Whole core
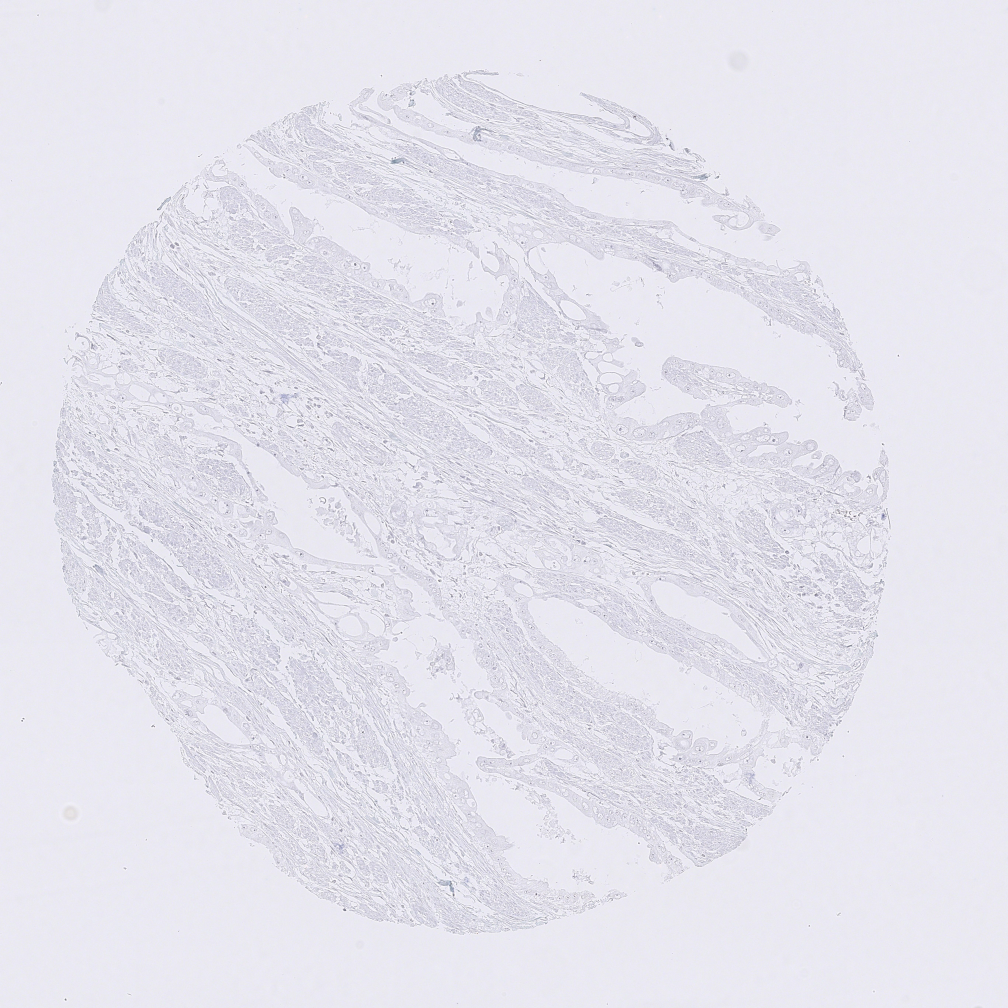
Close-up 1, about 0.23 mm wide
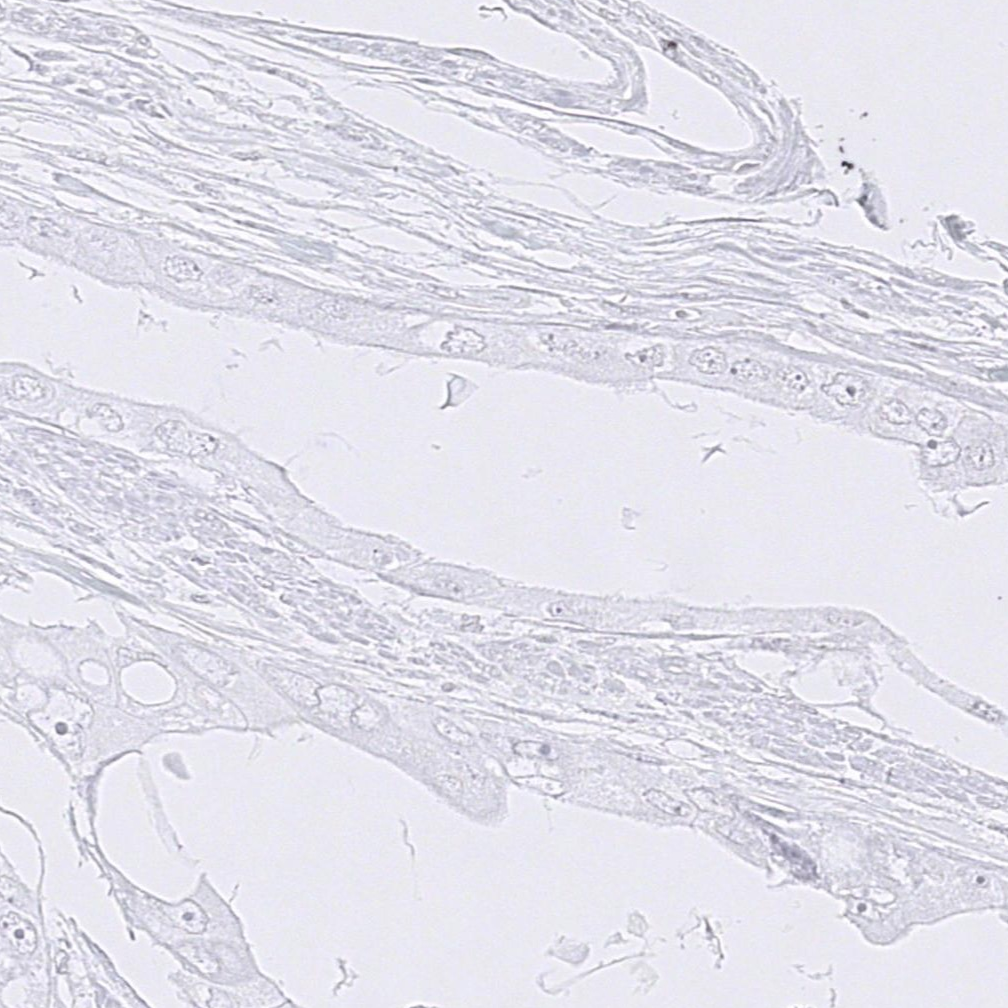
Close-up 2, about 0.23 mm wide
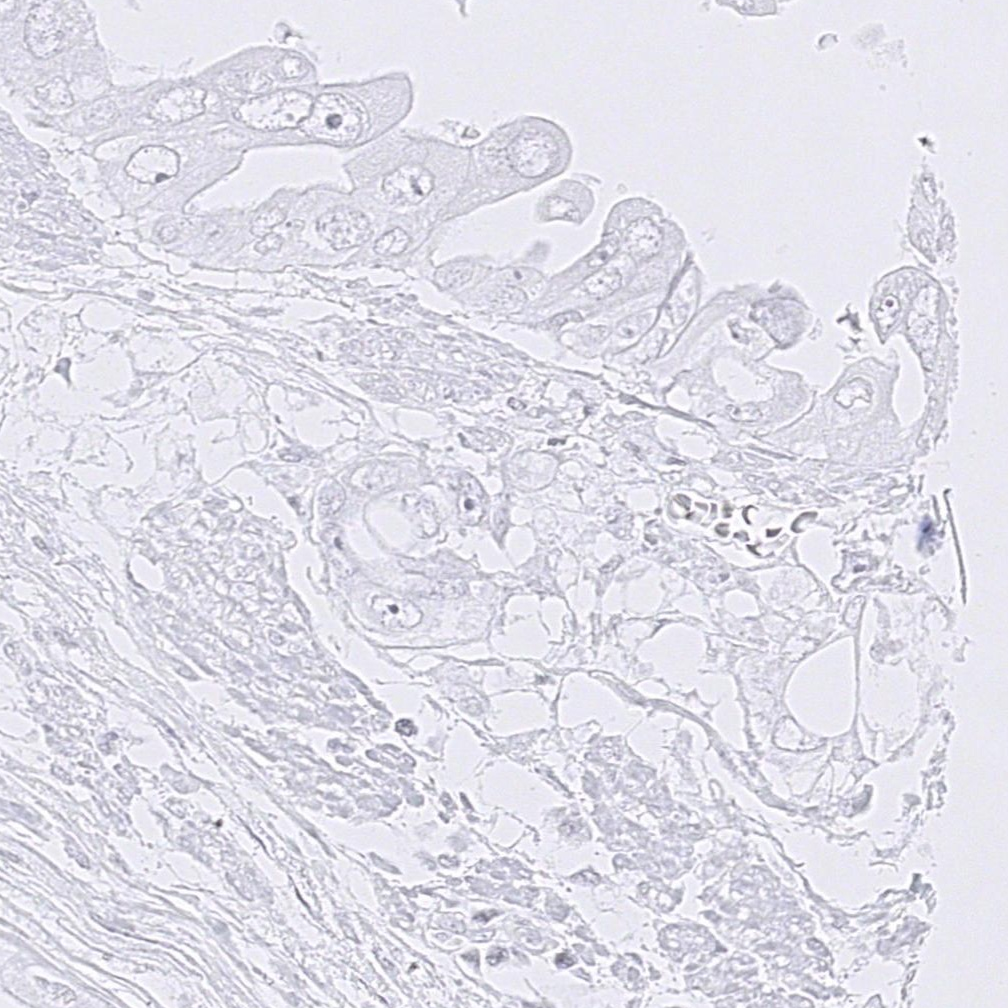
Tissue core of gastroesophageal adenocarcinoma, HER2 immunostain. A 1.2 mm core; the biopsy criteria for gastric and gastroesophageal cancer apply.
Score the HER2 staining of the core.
IHC score: 0, negative. This score means no group of 5 or more tumor cells with membrane staining.